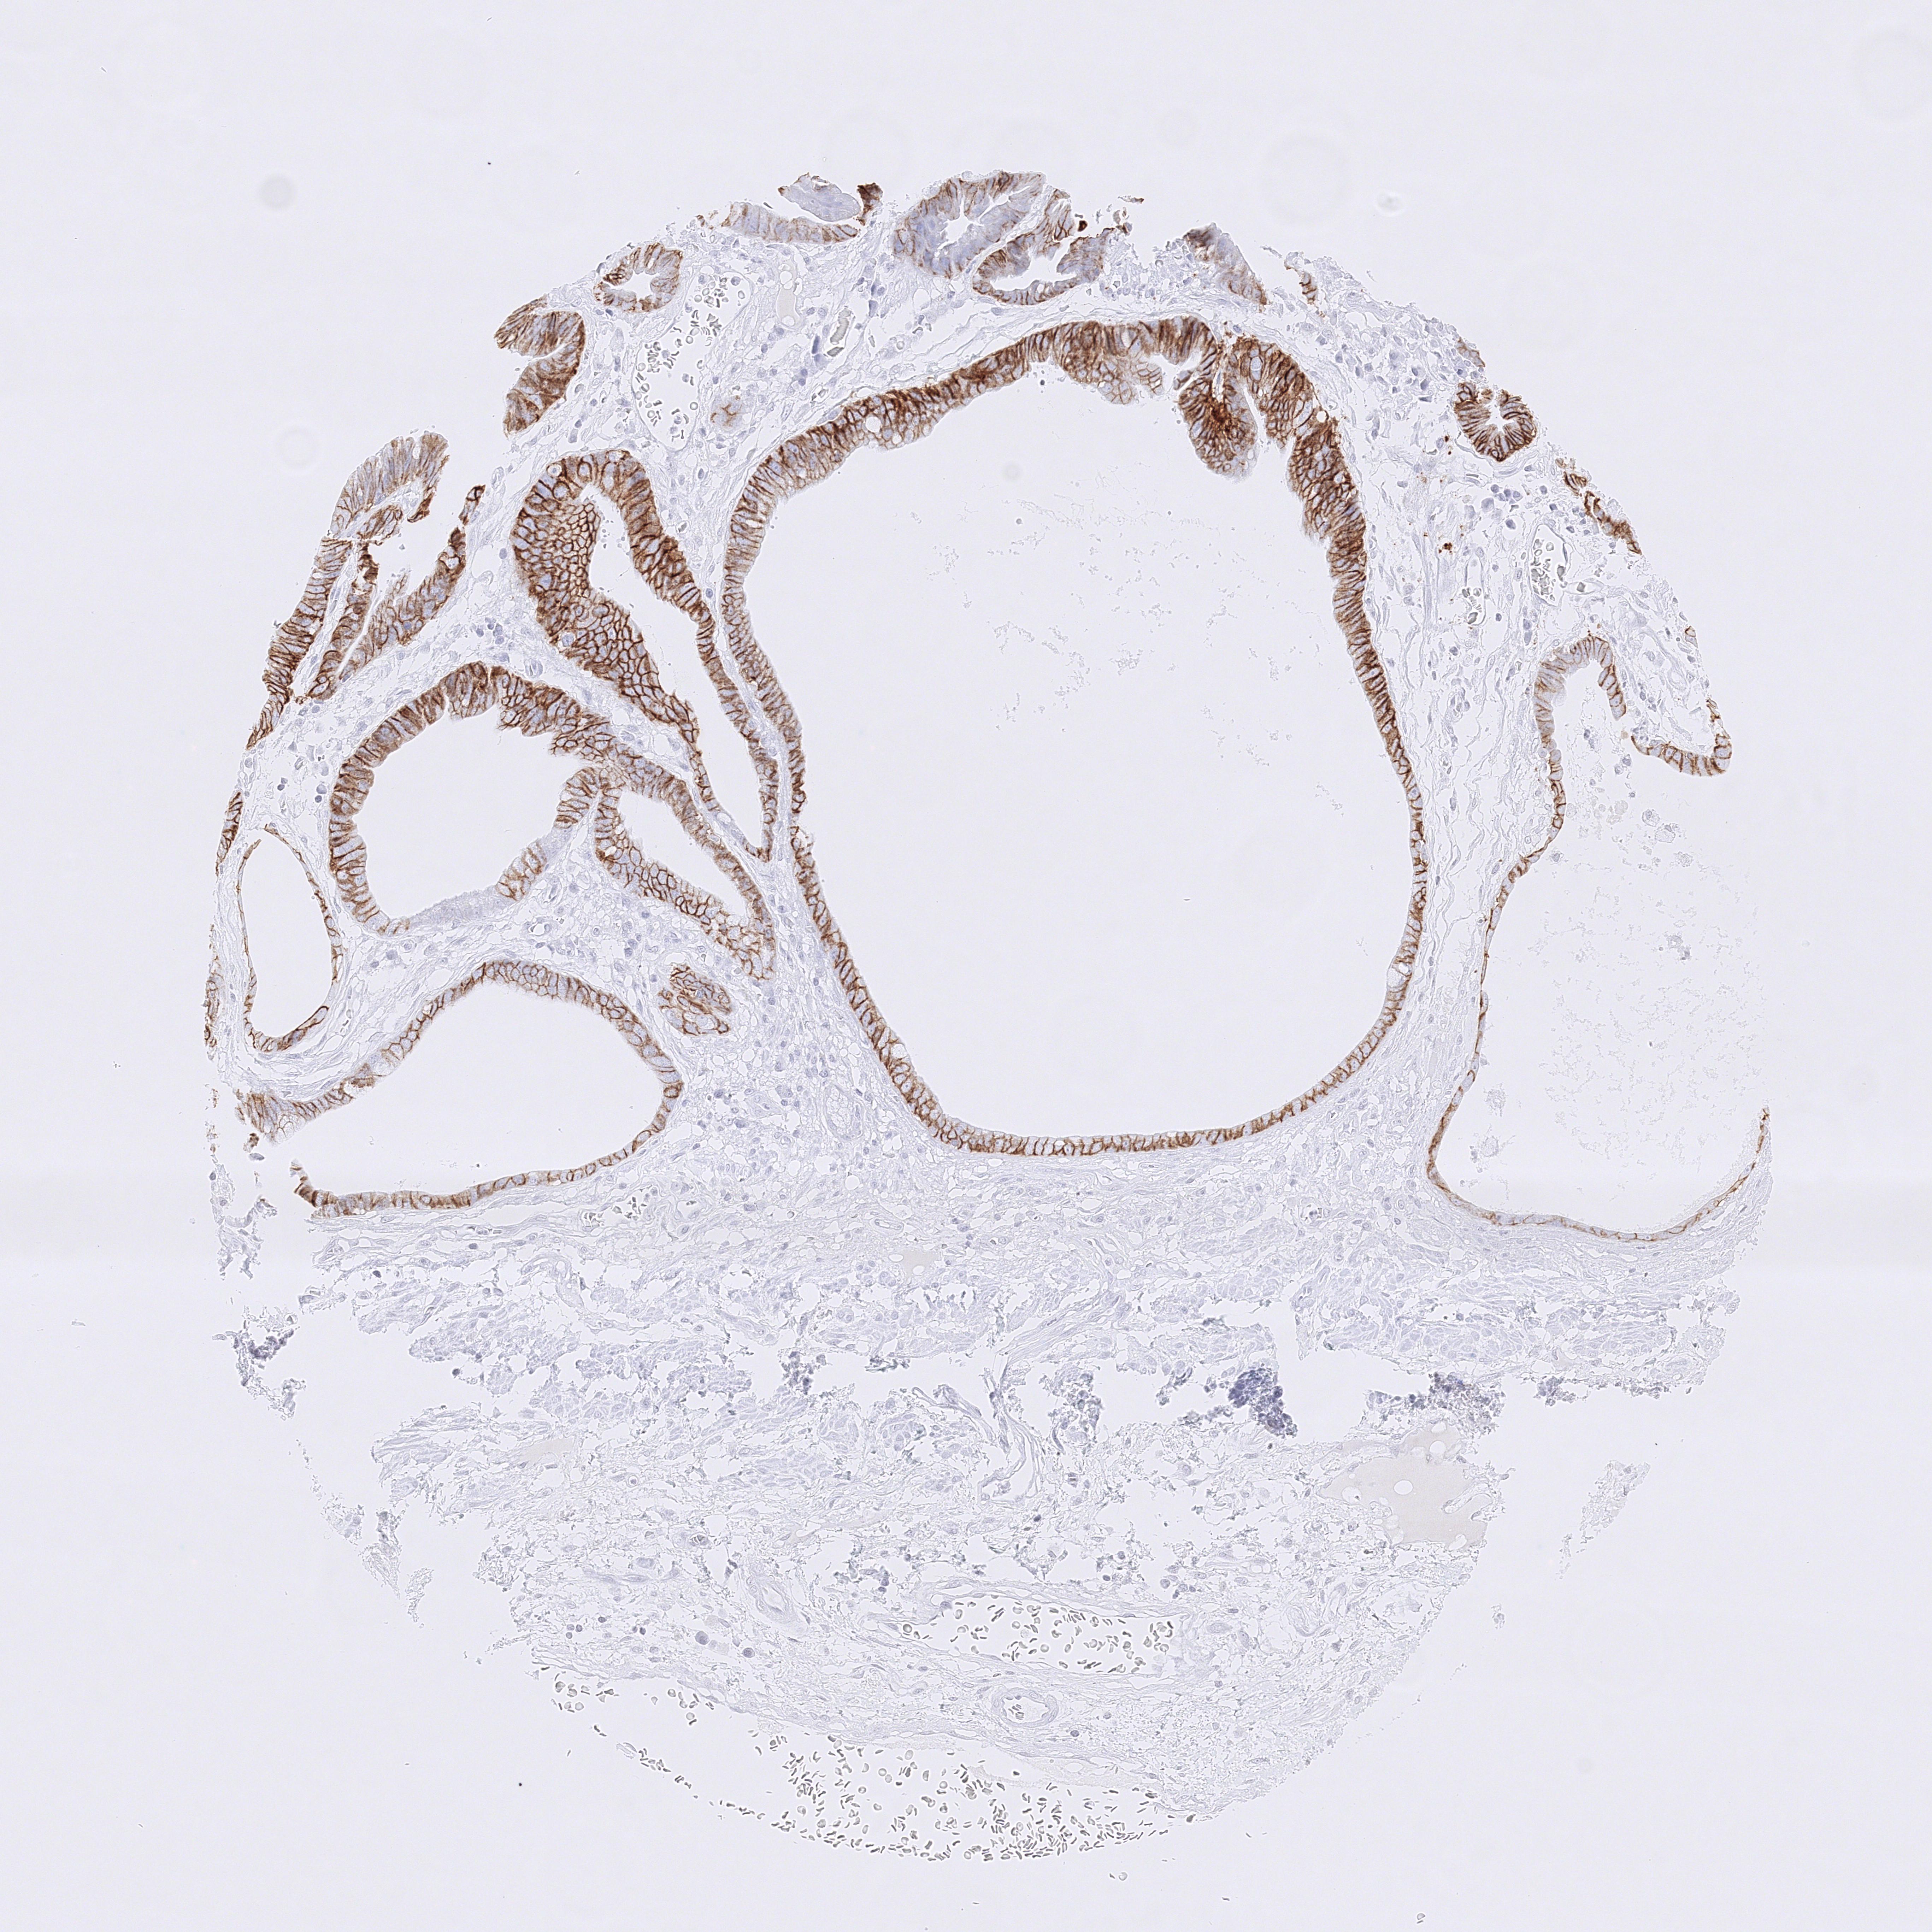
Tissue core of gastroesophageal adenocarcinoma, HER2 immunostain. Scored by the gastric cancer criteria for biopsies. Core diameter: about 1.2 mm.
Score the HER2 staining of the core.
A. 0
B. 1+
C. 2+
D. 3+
D. 3+